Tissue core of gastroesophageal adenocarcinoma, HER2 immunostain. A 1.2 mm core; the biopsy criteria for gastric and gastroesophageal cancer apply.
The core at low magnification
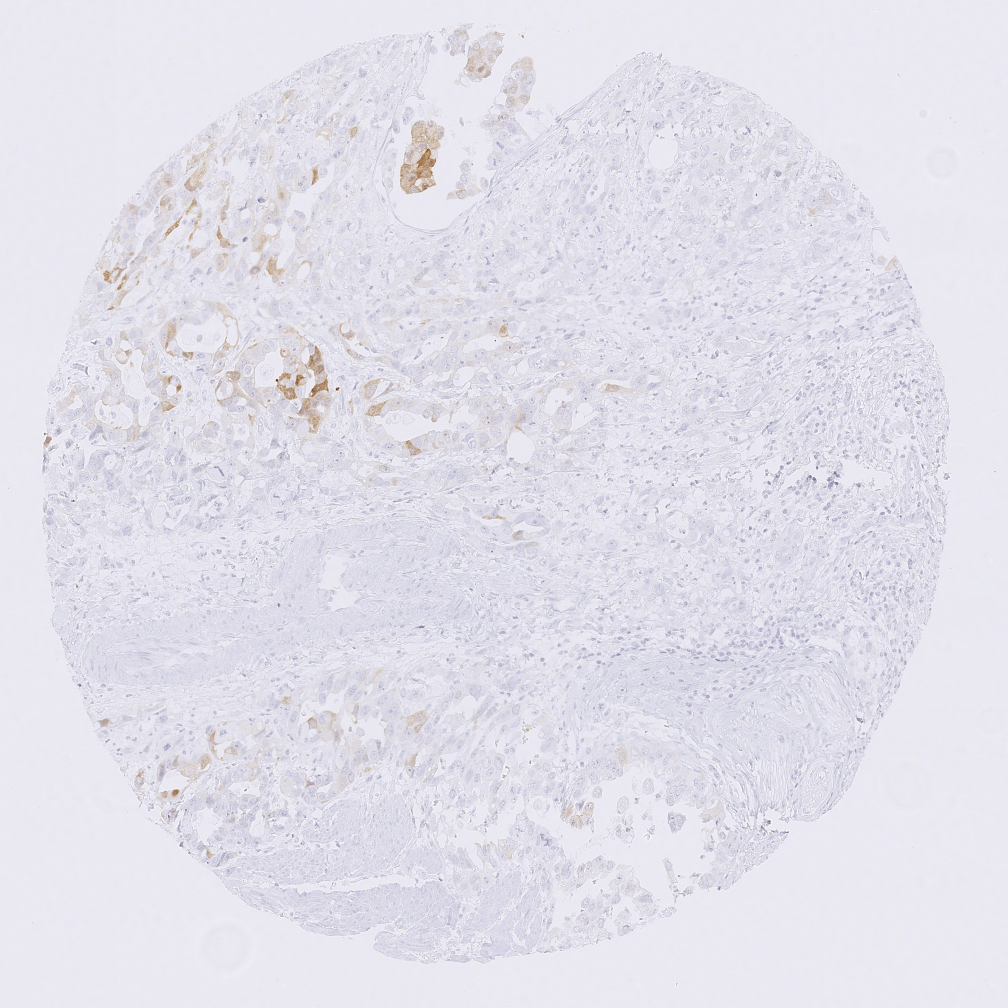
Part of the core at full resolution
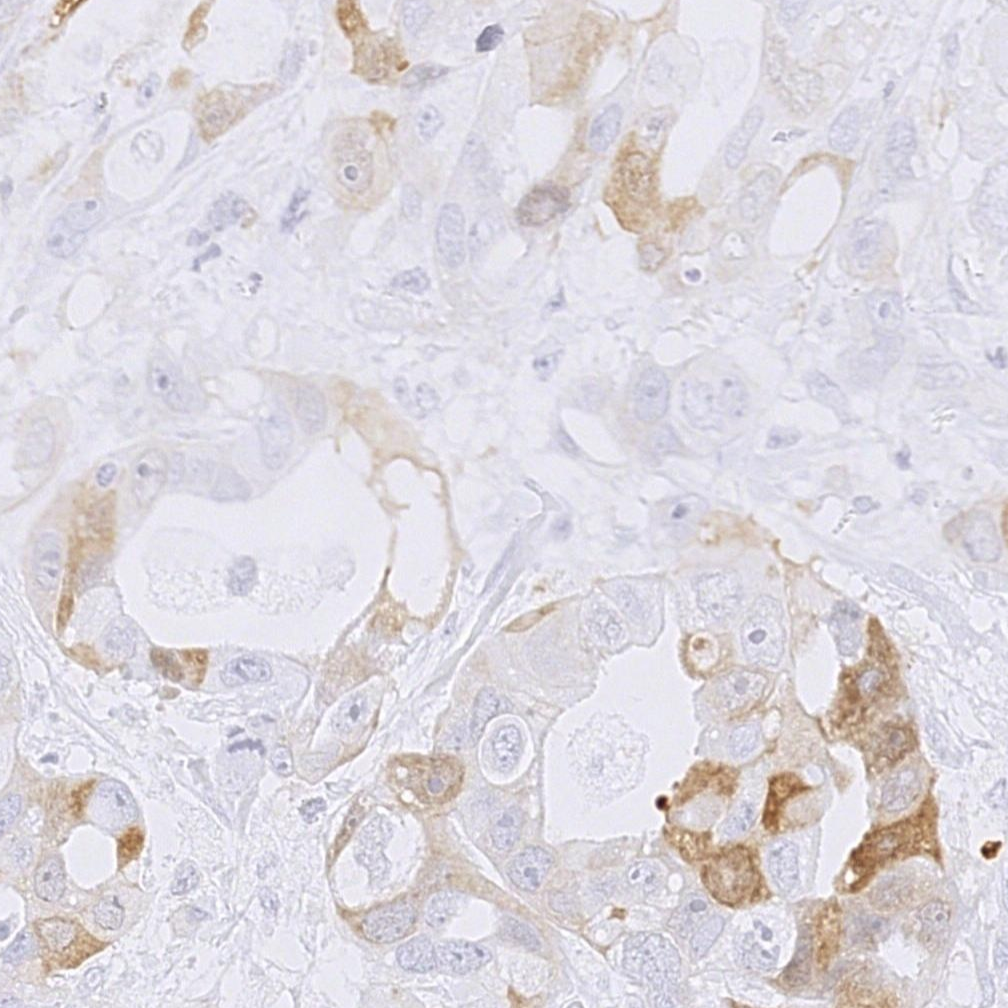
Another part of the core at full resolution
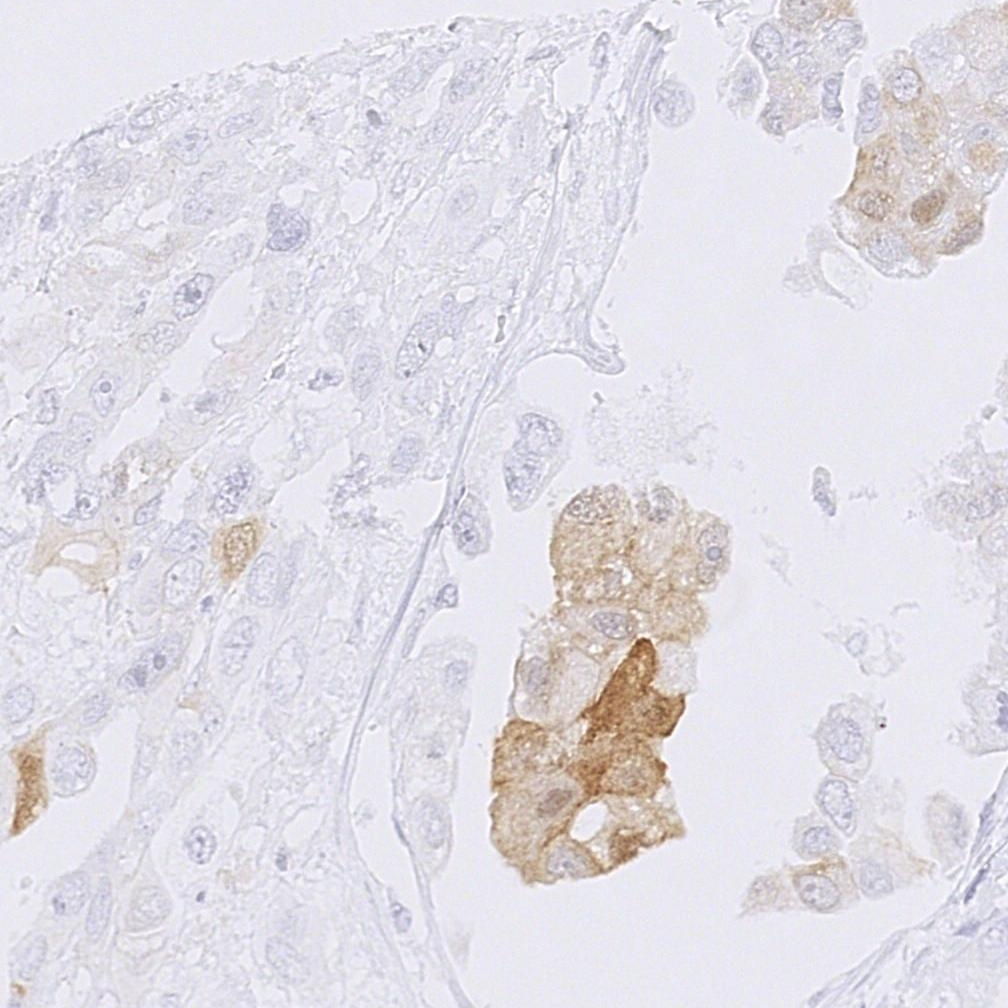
IHC score: 1+ (negative).